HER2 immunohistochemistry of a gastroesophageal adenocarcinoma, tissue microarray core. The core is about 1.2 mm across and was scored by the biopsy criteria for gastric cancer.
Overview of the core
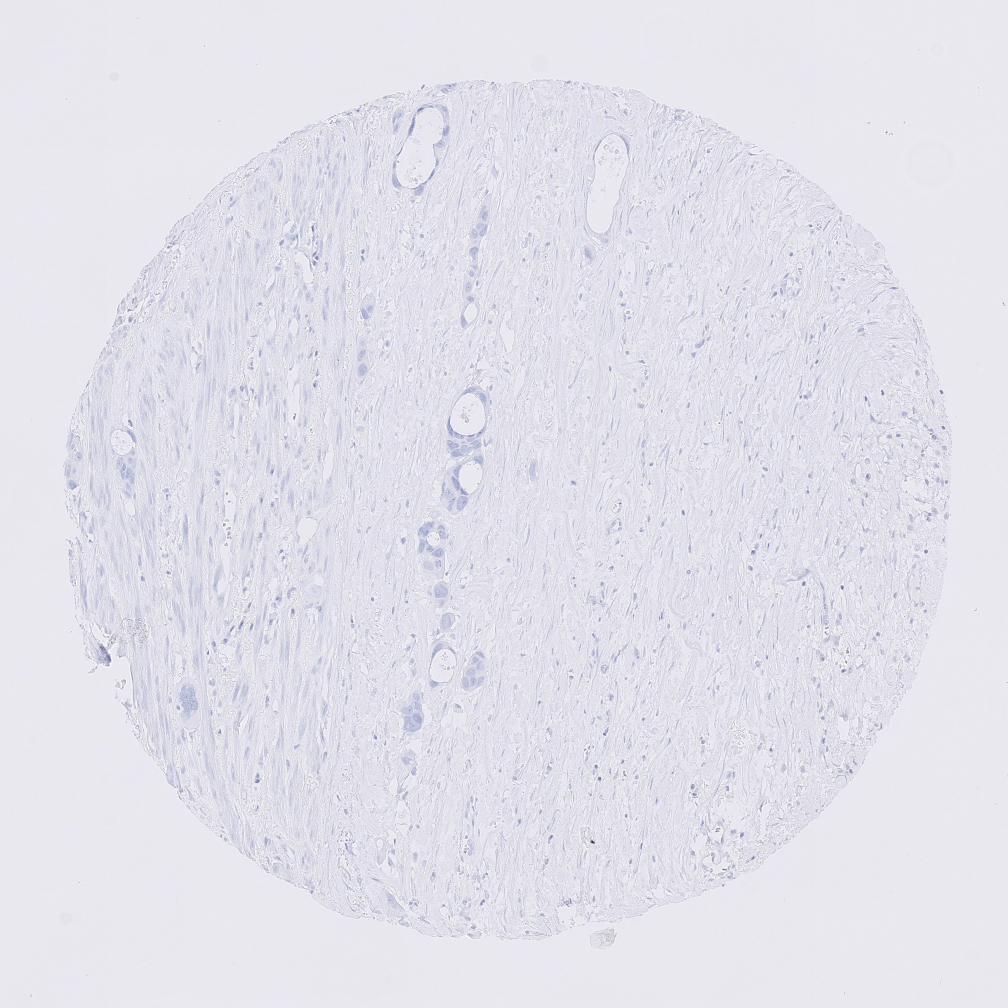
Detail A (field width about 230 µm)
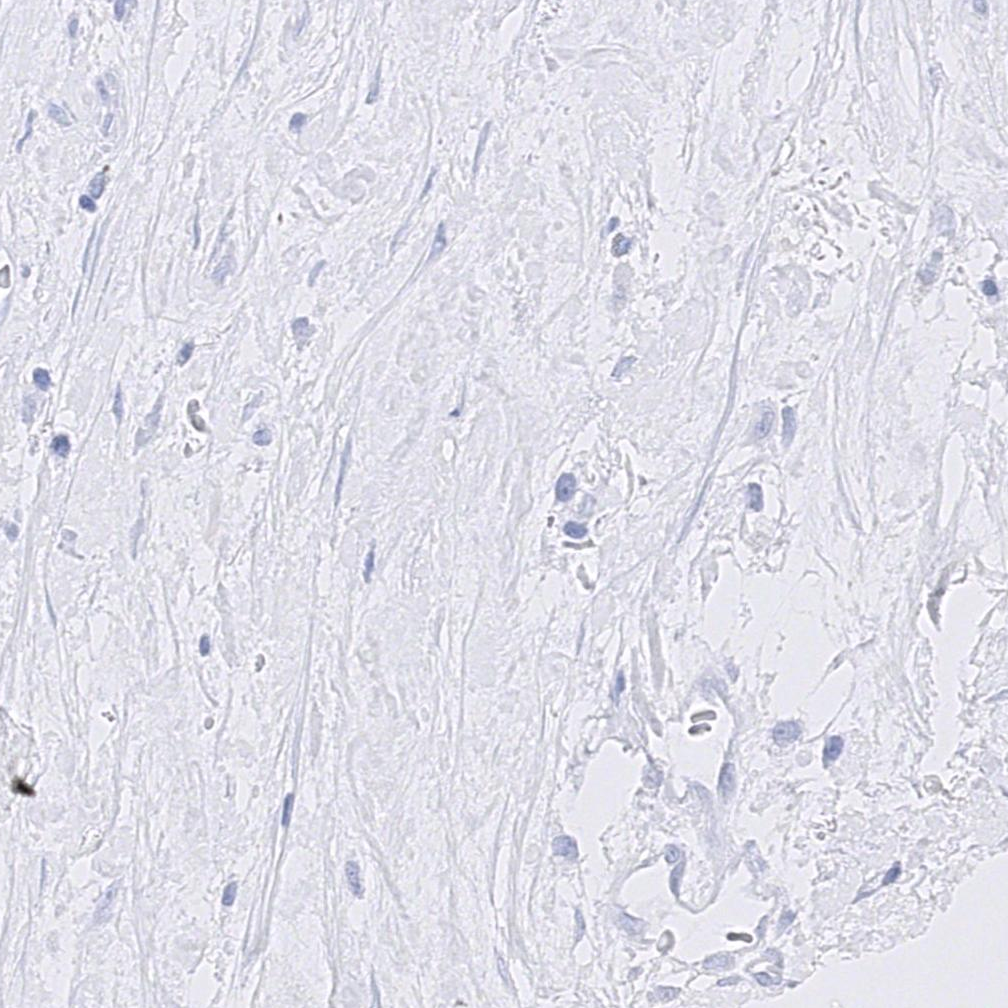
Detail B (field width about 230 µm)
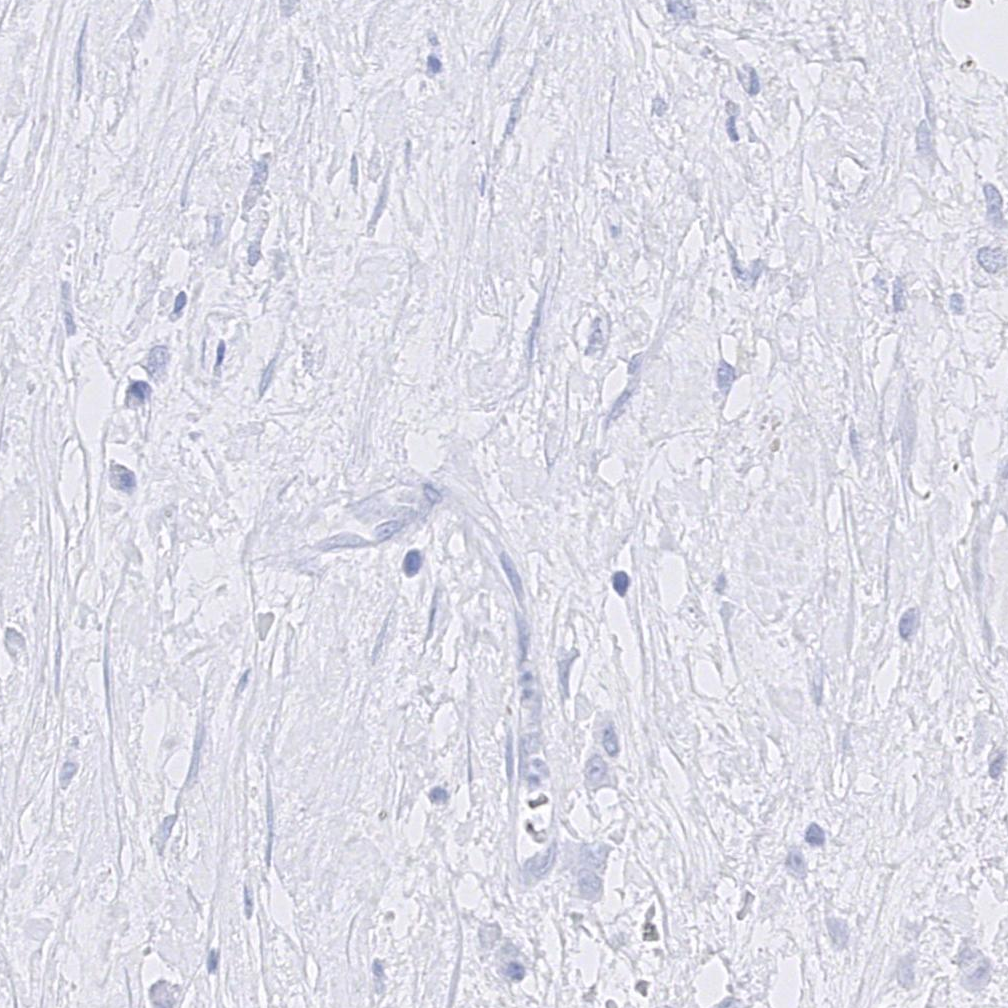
HER2 score 0, negative.